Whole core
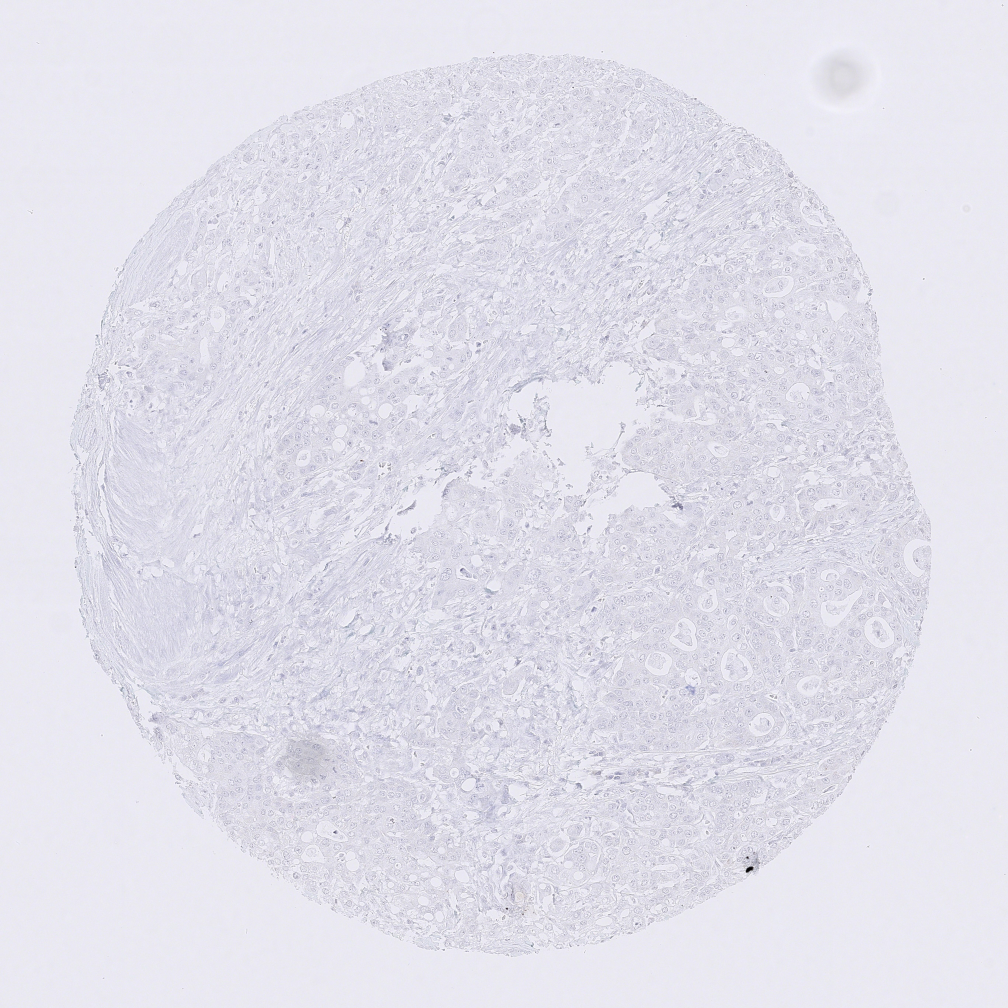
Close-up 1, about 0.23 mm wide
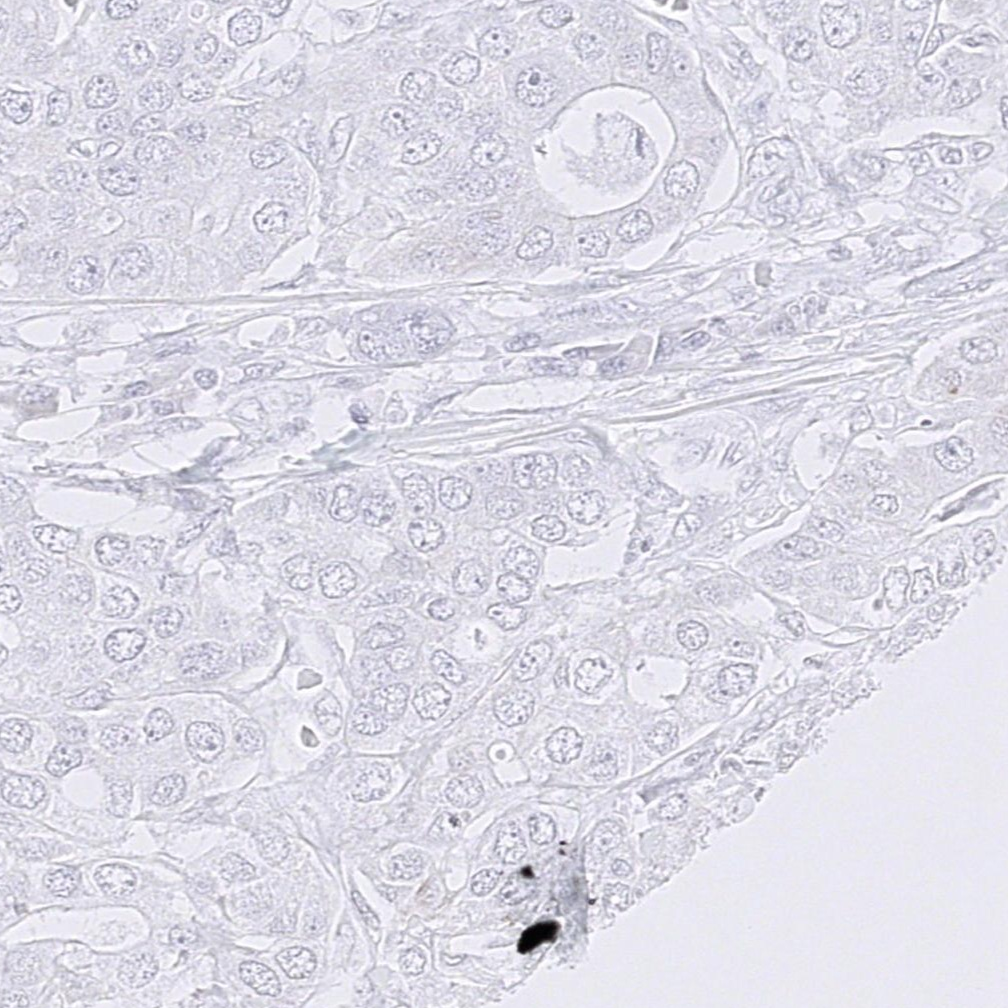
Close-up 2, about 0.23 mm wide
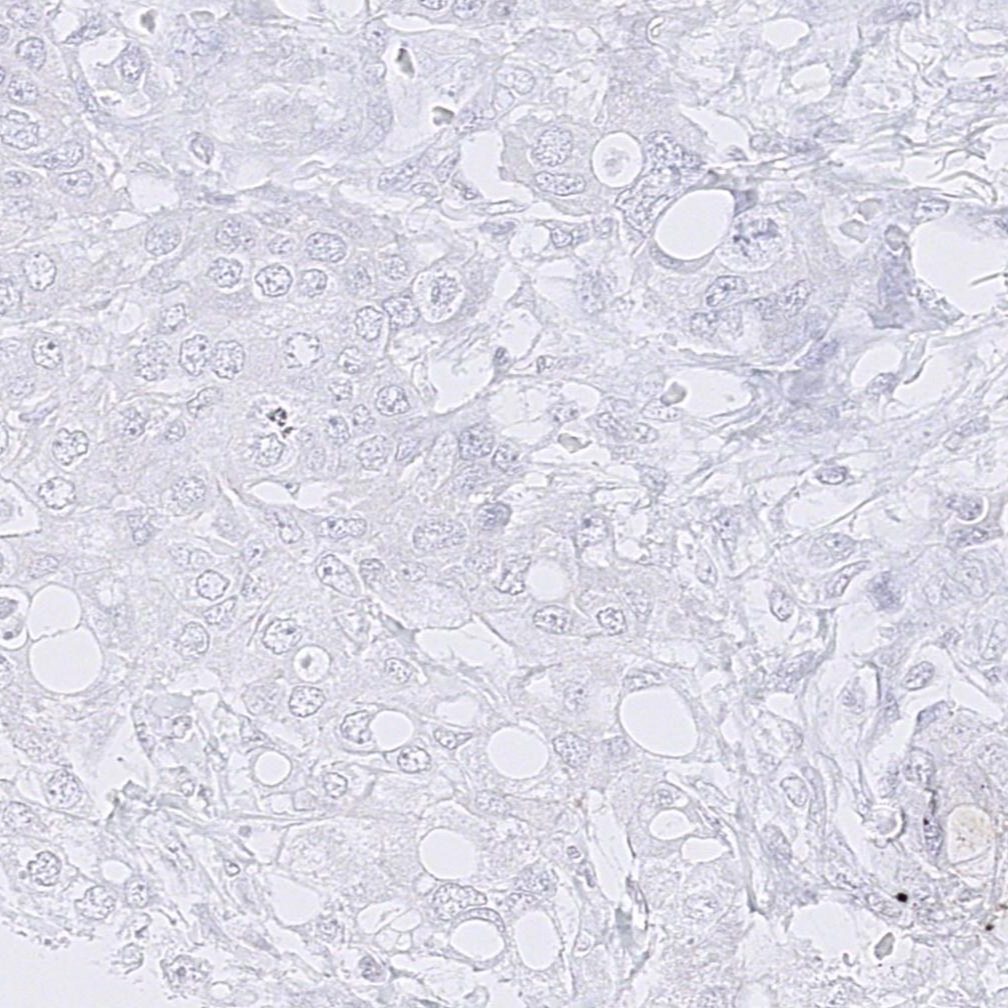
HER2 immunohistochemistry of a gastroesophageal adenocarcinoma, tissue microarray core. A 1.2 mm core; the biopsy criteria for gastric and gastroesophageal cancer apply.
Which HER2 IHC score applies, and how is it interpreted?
IHC score 0, defined as no group of 5 or more tumor cells with membrane staining. The result is negative.